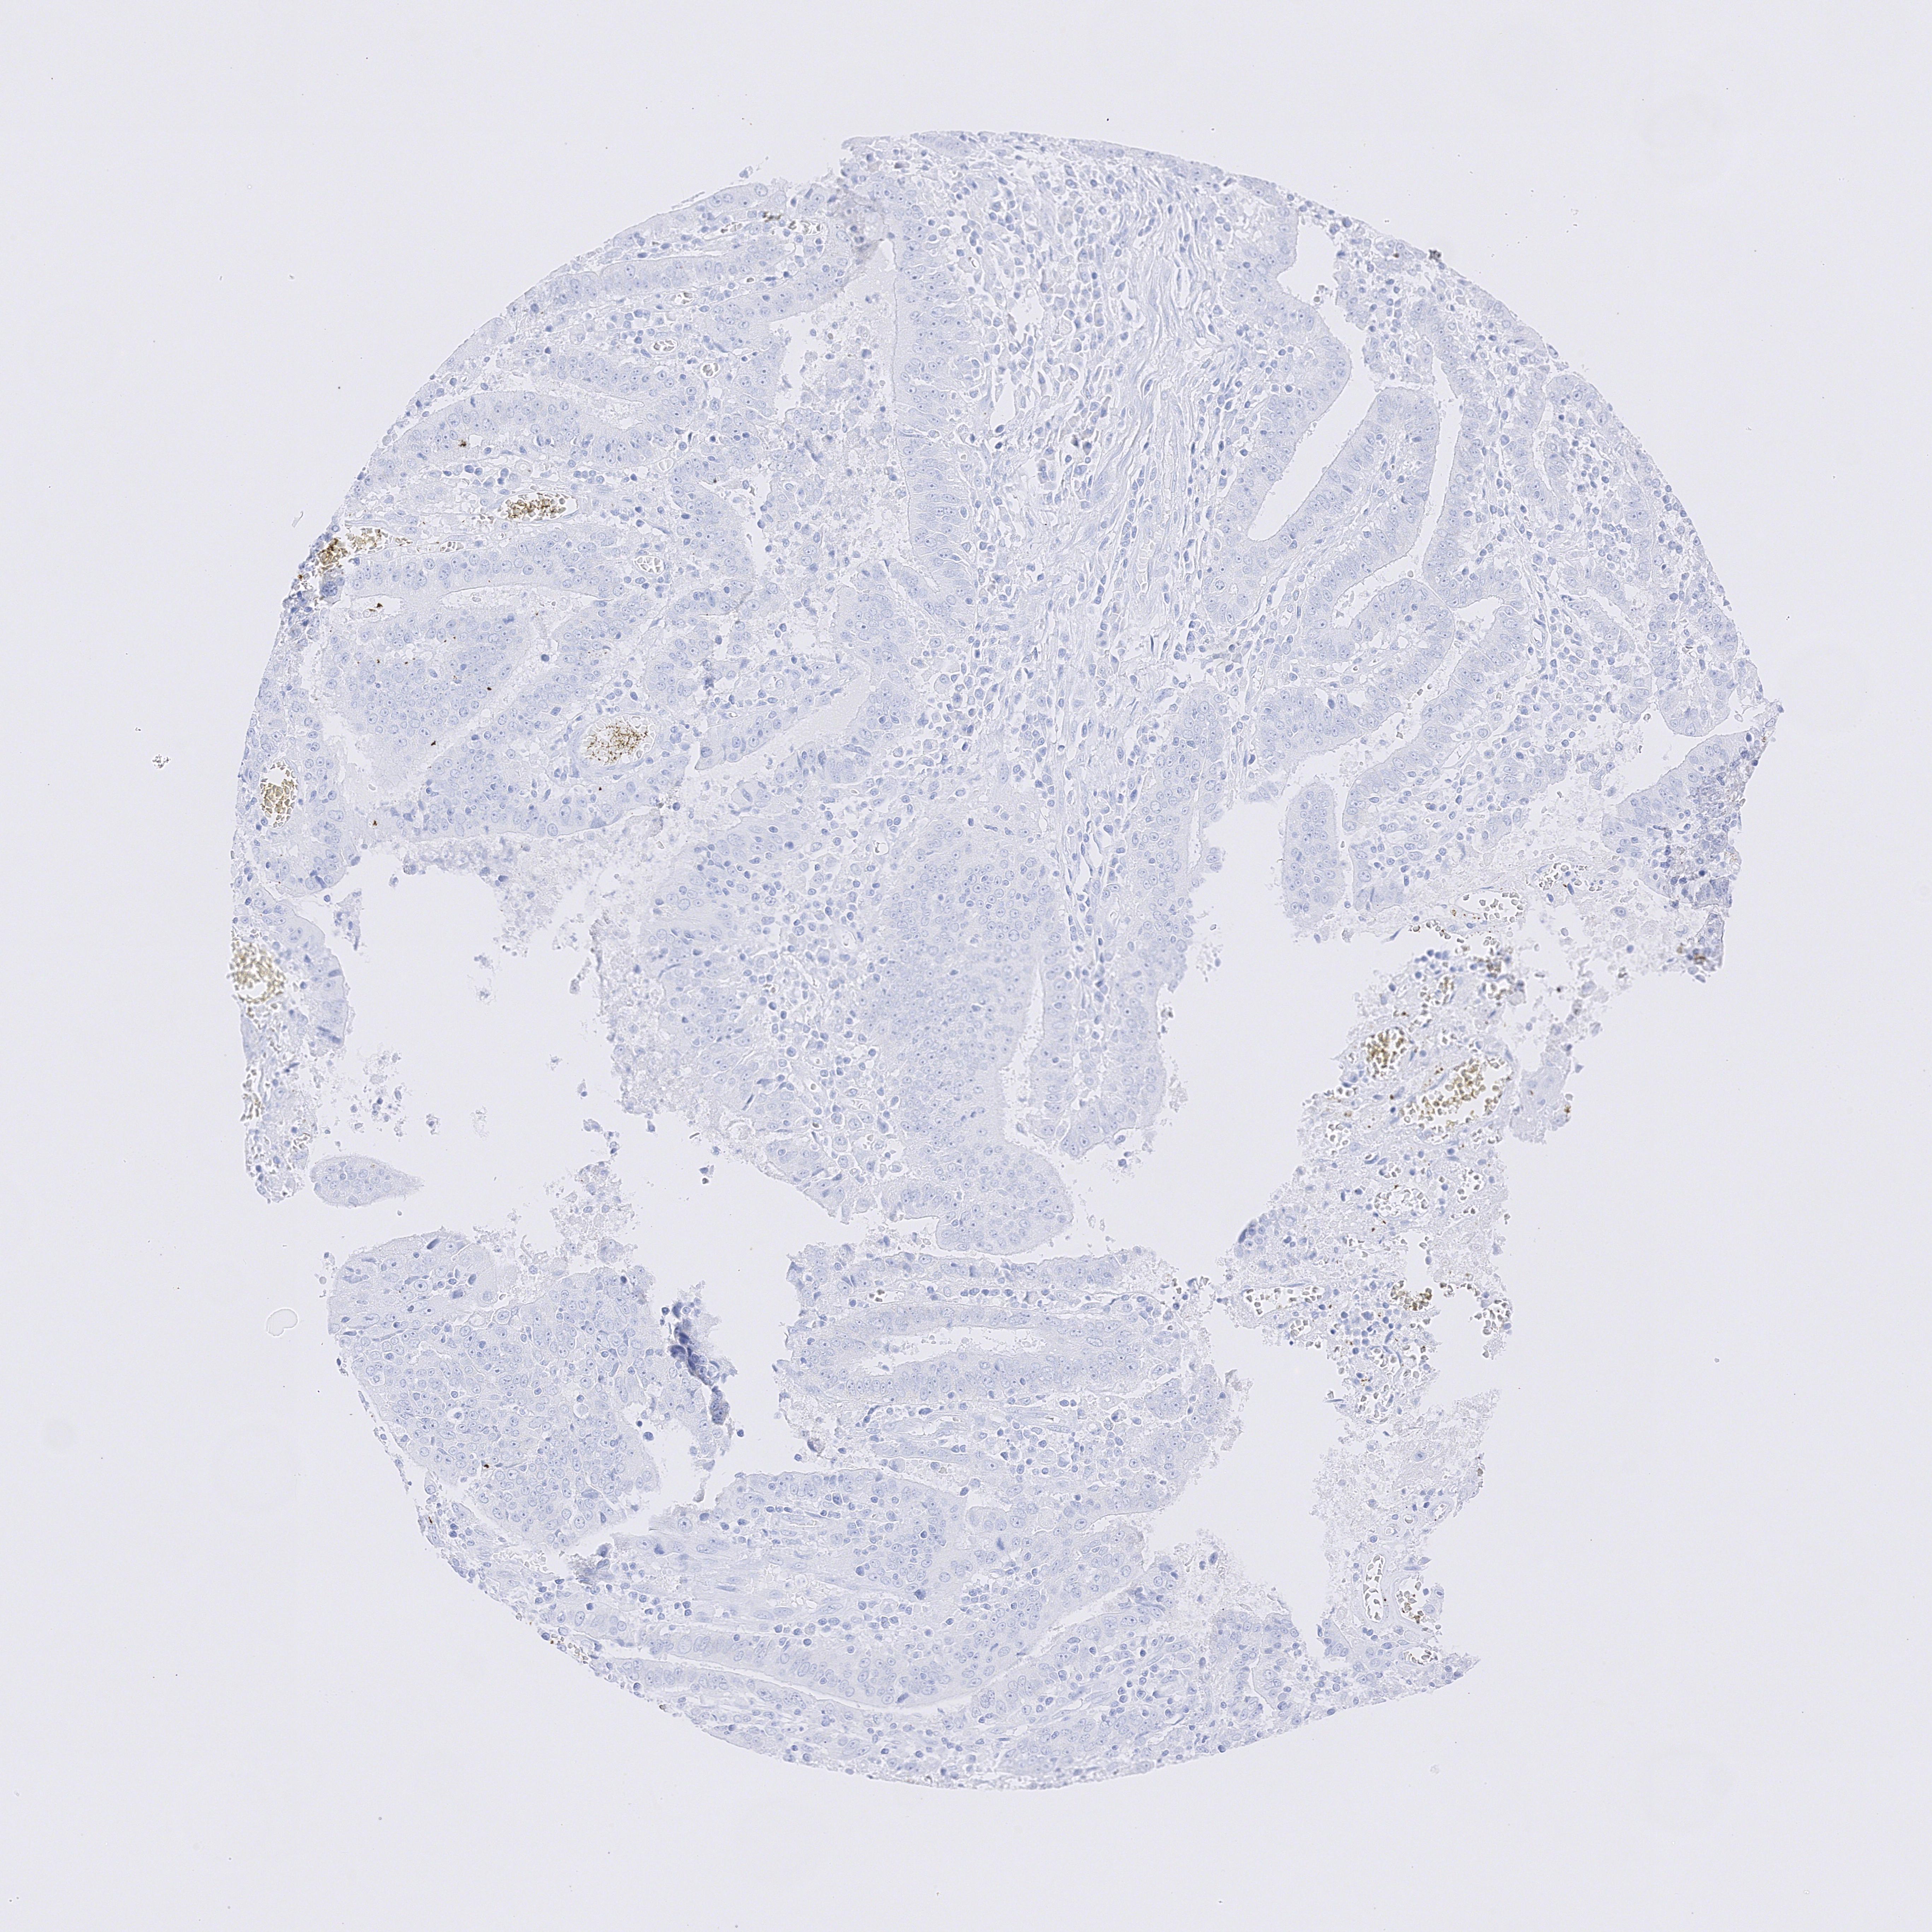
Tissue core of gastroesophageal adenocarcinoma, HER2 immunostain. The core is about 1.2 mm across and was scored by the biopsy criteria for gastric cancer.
HER2 IHC score 0, defined as no group of 5 or more tumor cells with membrane staining. The result is negative.